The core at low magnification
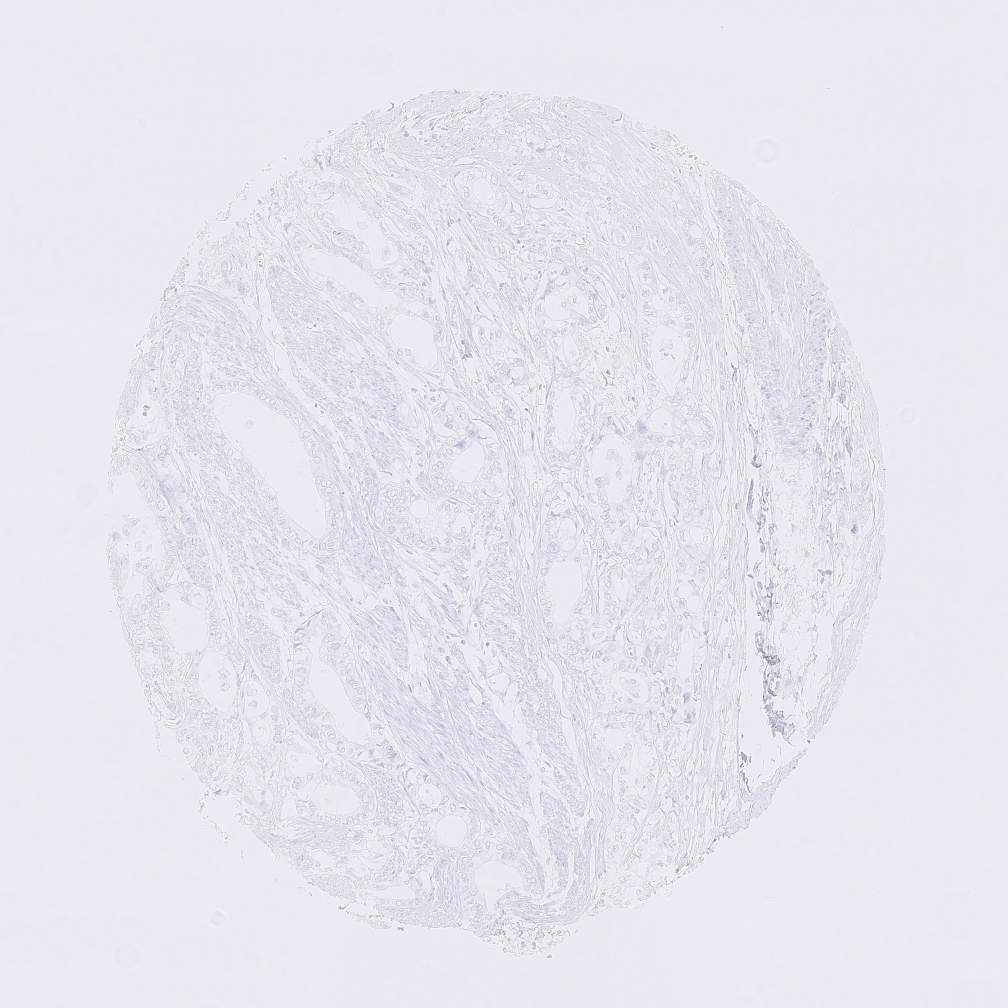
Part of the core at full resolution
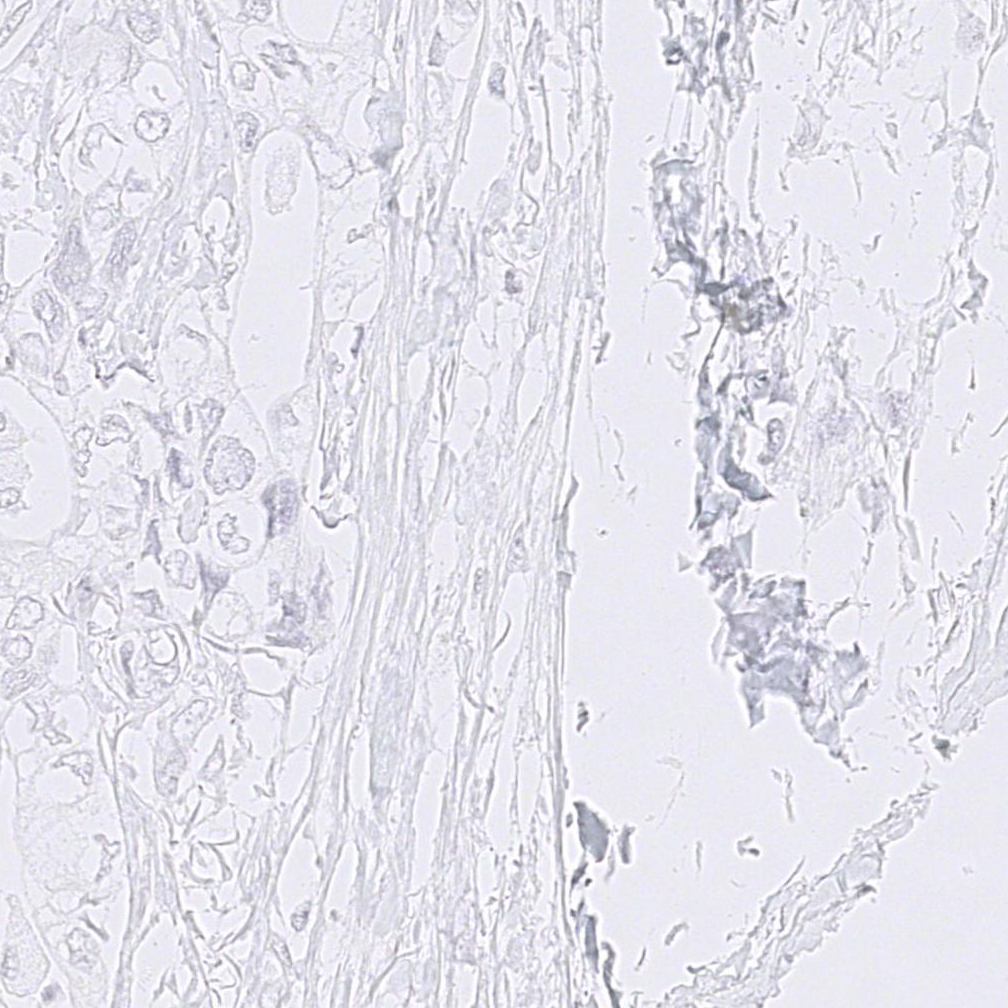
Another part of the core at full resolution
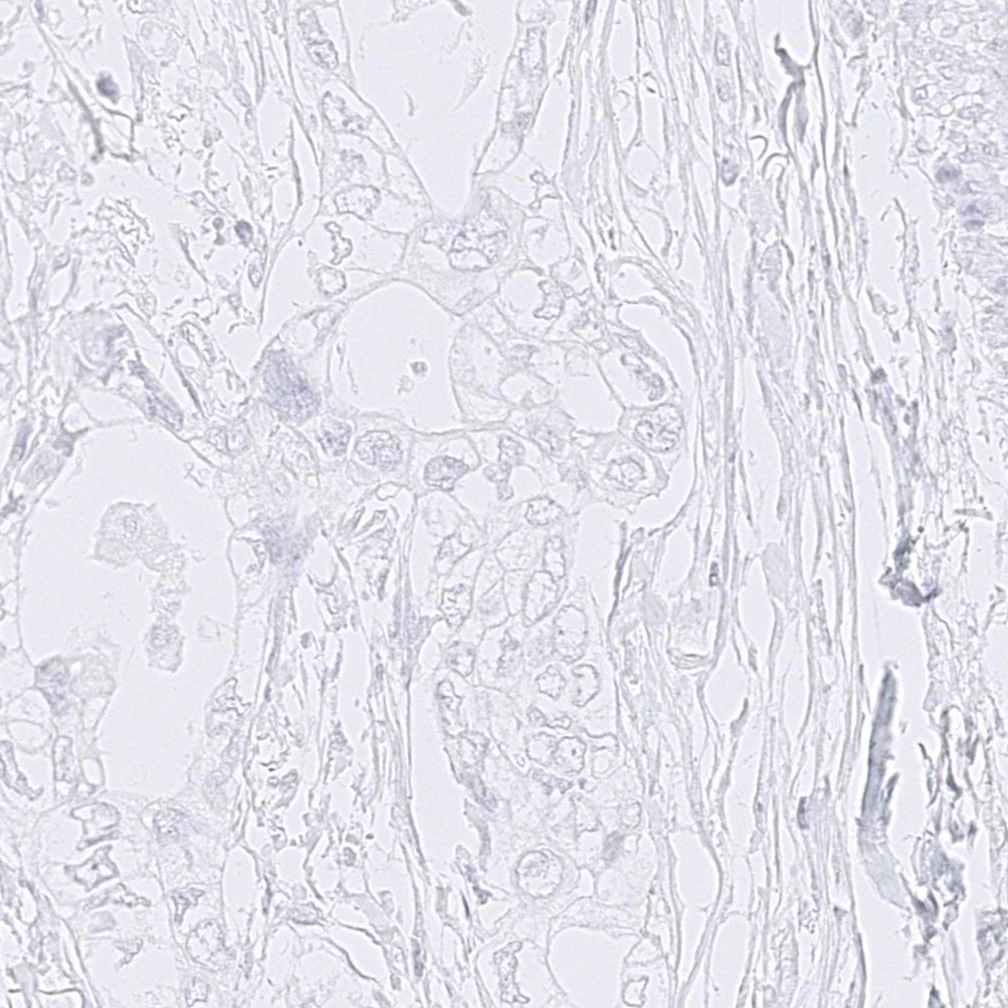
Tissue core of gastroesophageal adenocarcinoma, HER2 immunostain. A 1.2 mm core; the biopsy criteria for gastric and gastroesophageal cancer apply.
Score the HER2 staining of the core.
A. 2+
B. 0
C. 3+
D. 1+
B. 0